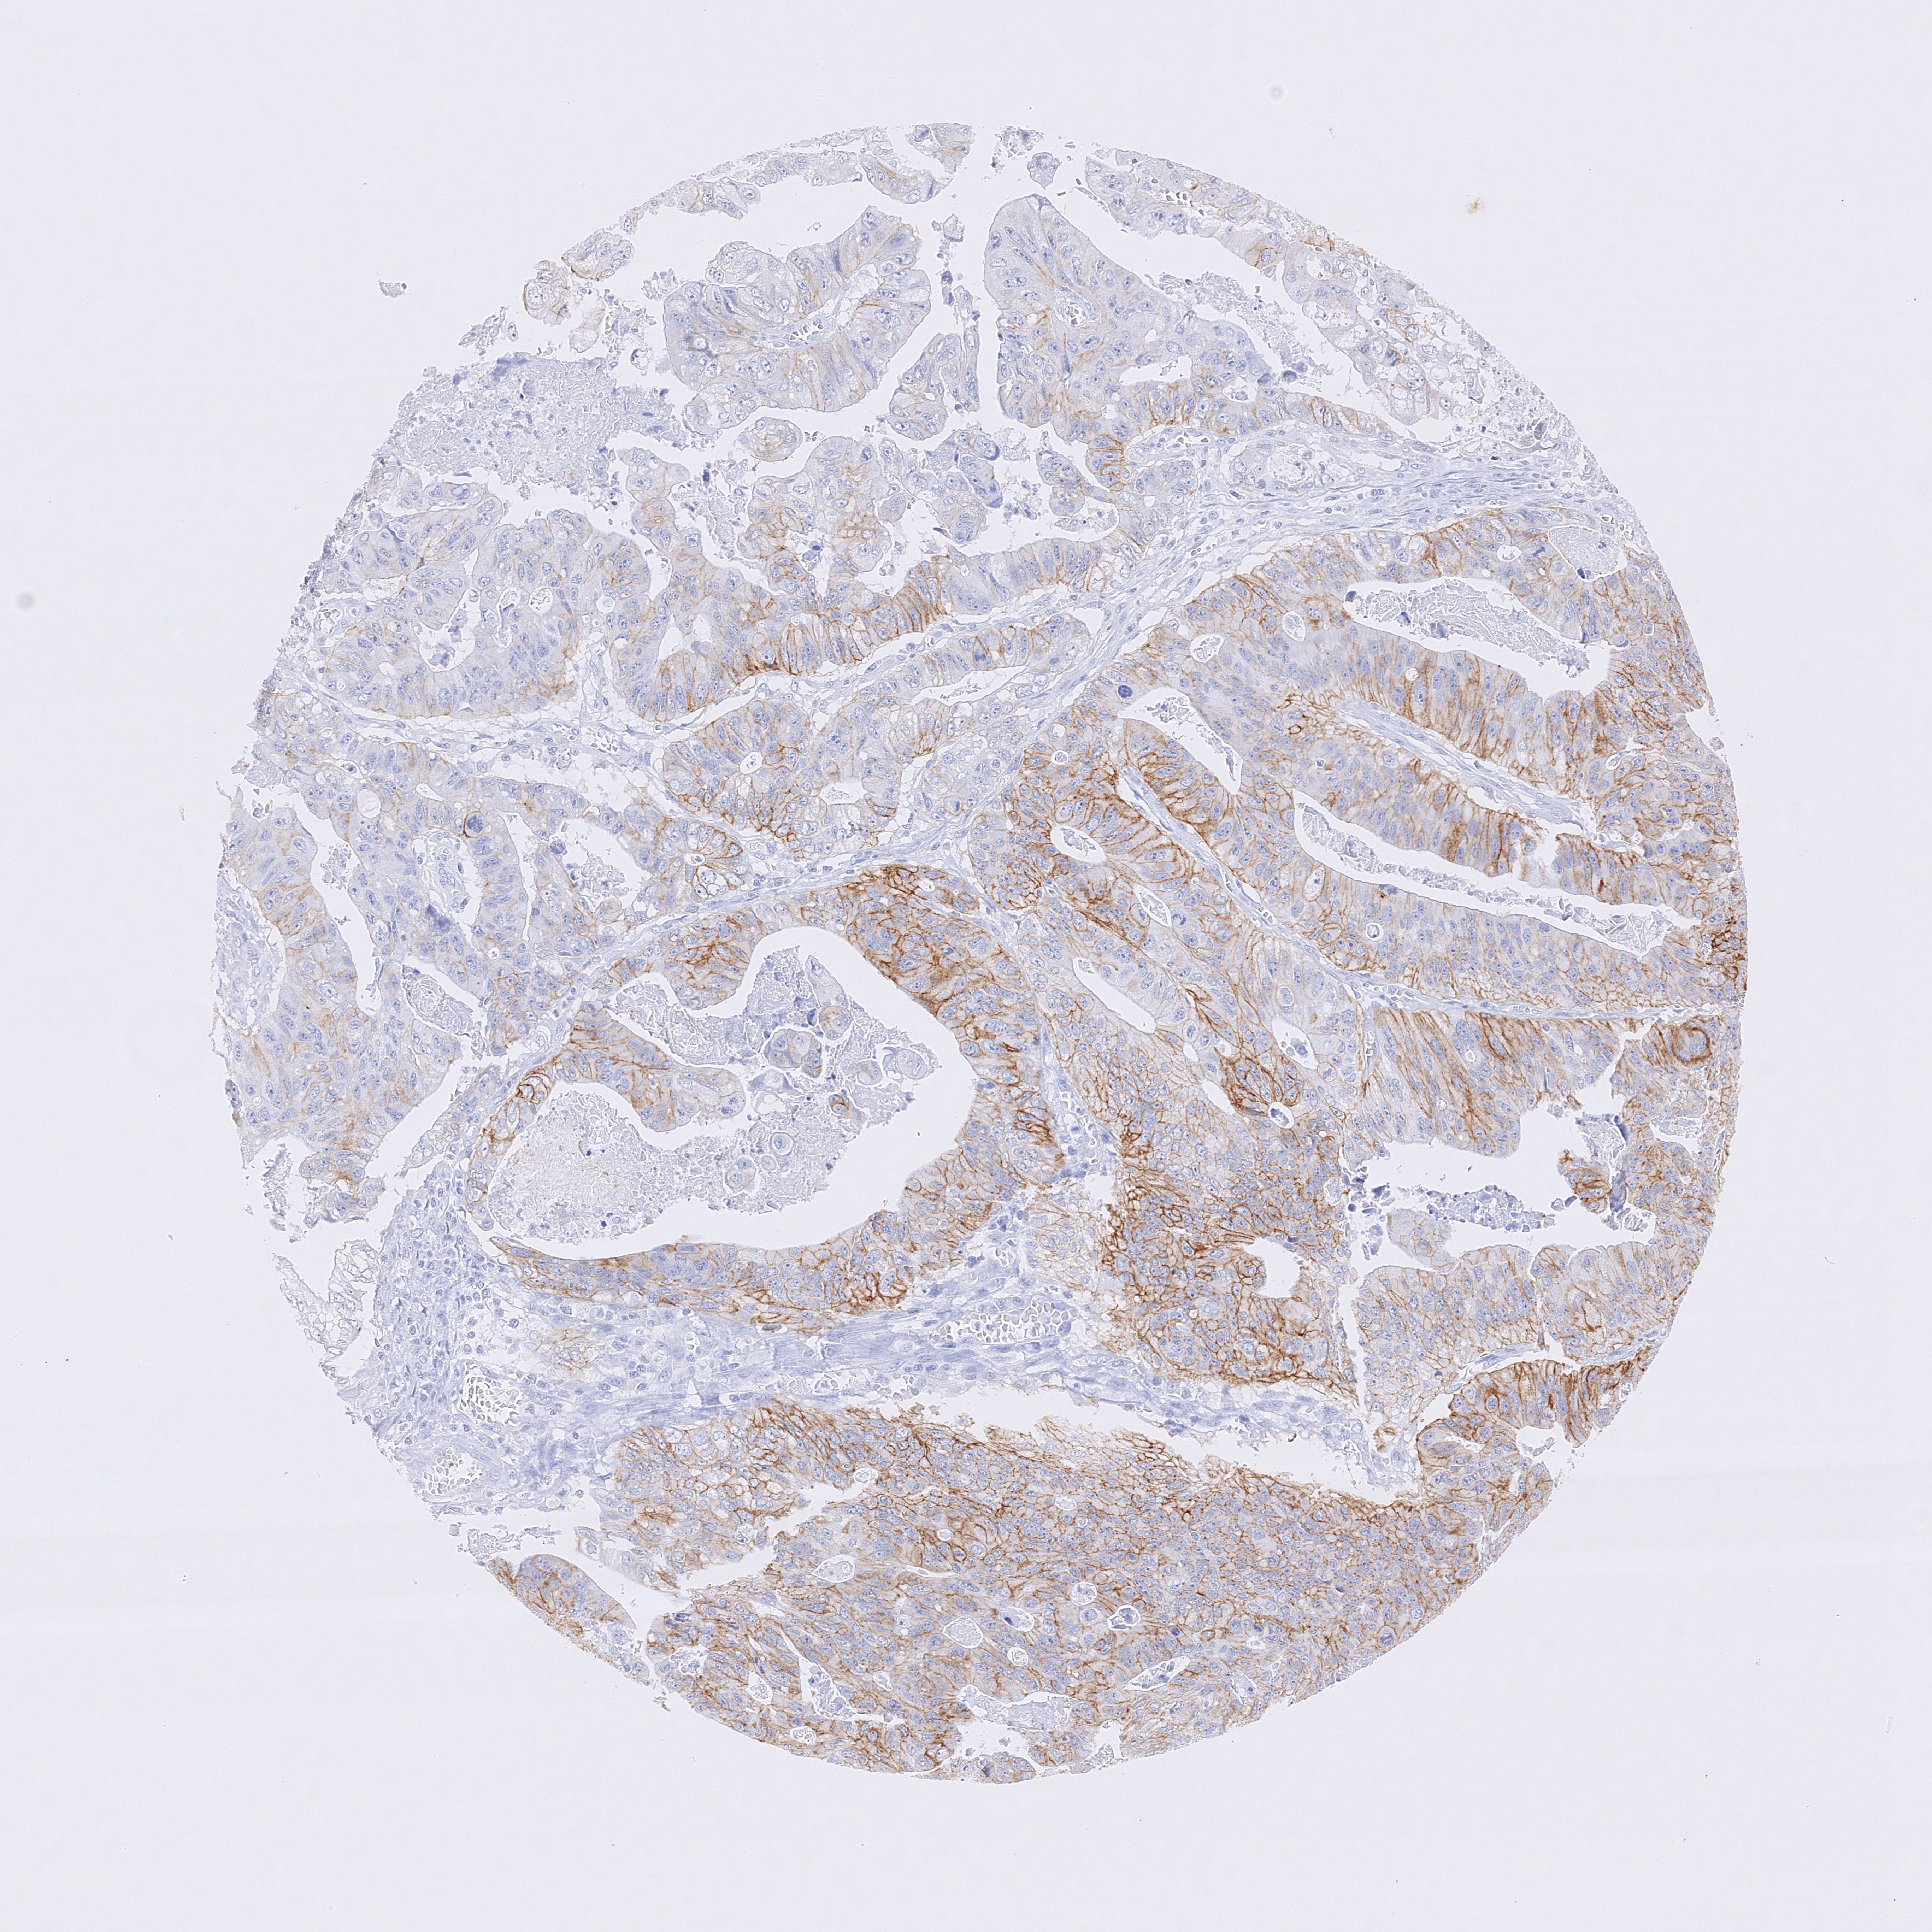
HER2 immunohistochemistry of a gastroesophageal adenocarcinoma, tissue microarray core.
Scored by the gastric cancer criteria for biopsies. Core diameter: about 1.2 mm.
Equivocal for HER2 by immunohistochemistry (score 2+).
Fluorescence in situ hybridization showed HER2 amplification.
IHC 2+ with this result gives a final HER2 status of positive.